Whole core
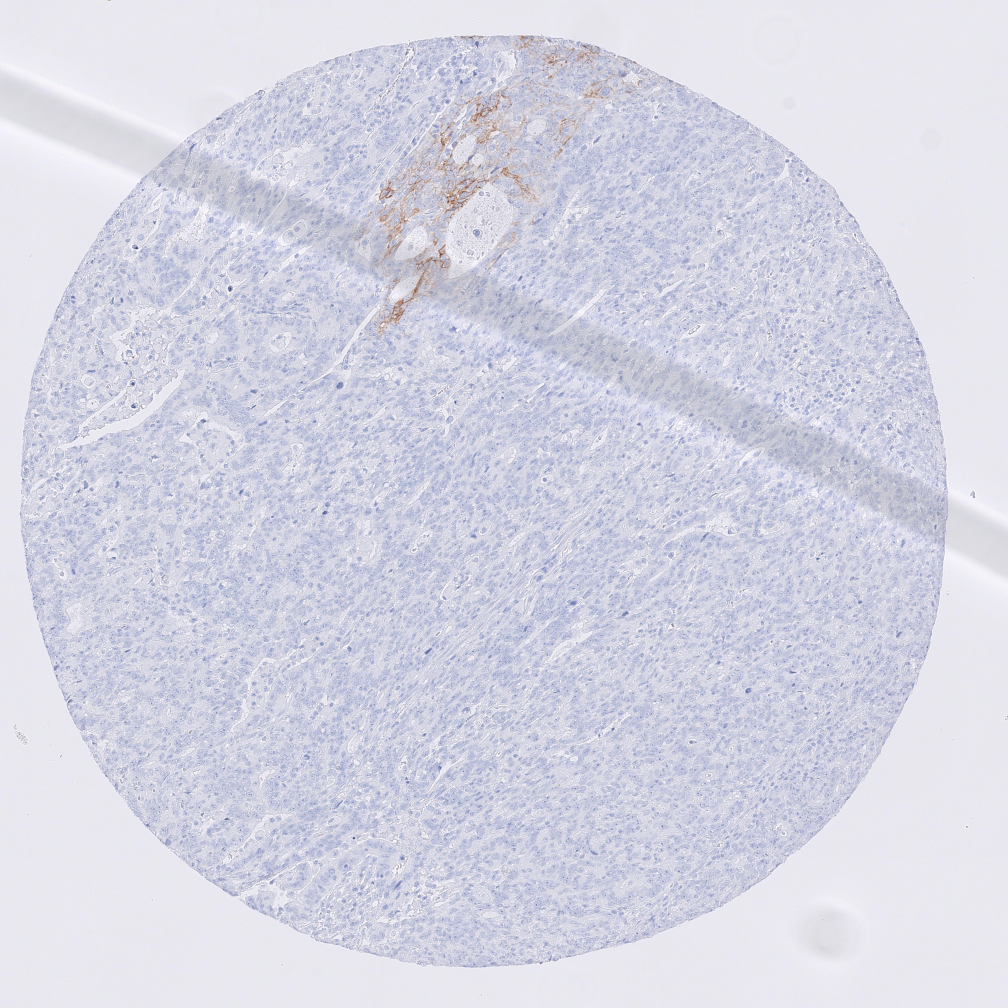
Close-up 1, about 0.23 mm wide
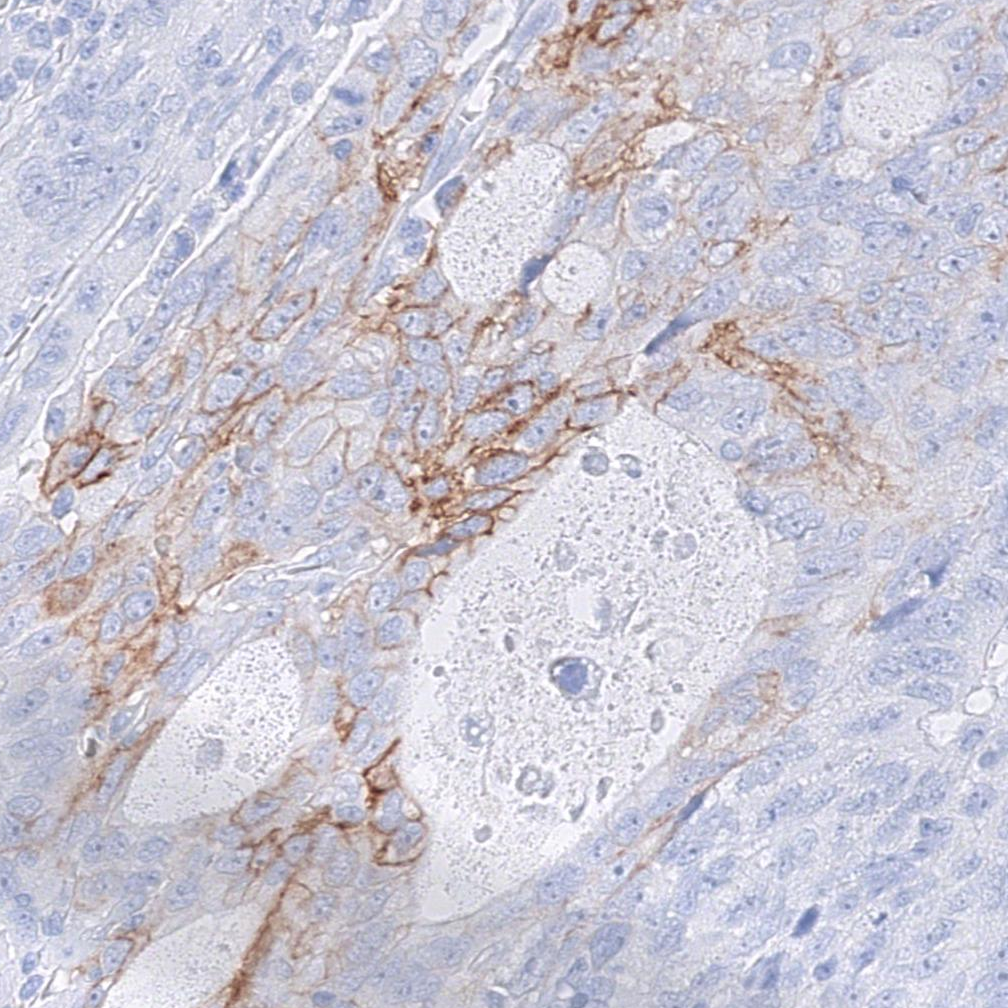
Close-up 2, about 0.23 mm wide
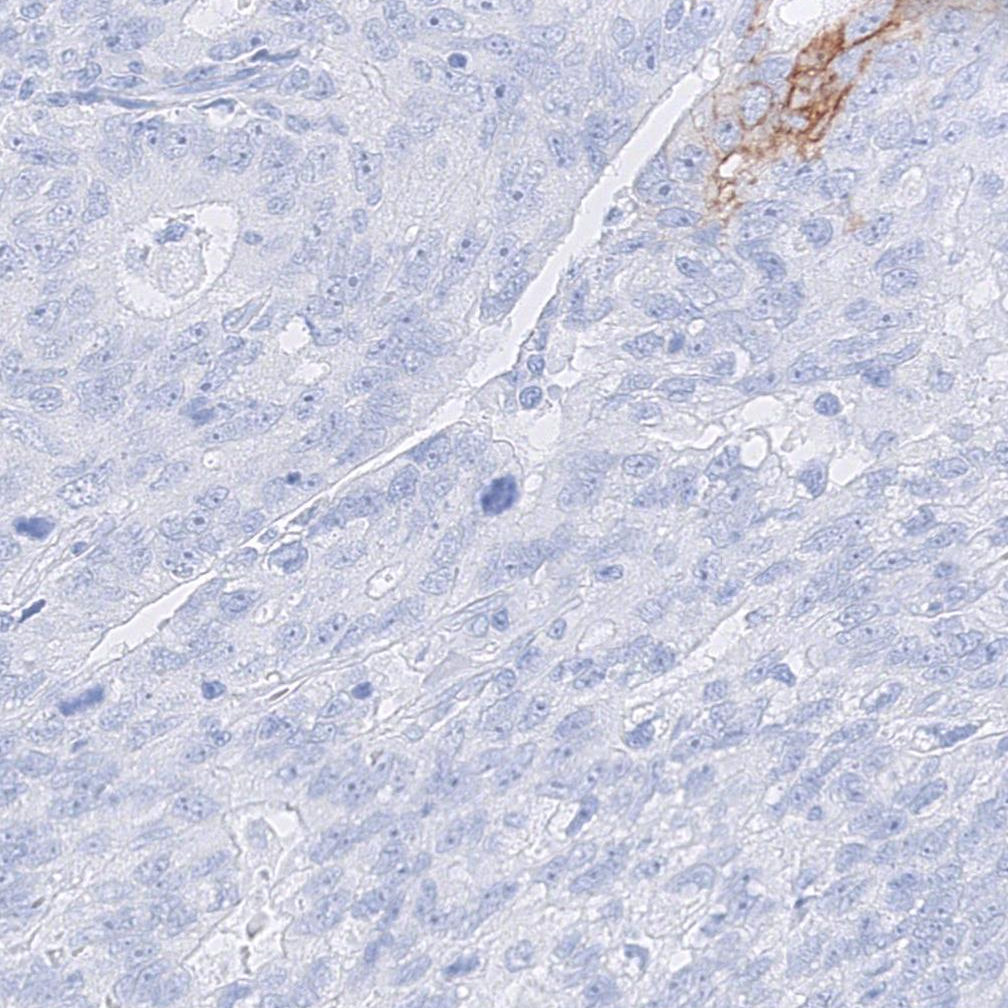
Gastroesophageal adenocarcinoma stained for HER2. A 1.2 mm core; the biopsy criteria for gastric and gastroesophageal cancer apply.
{"her2_ihc_score": "3+", "interpretation": "positive"}